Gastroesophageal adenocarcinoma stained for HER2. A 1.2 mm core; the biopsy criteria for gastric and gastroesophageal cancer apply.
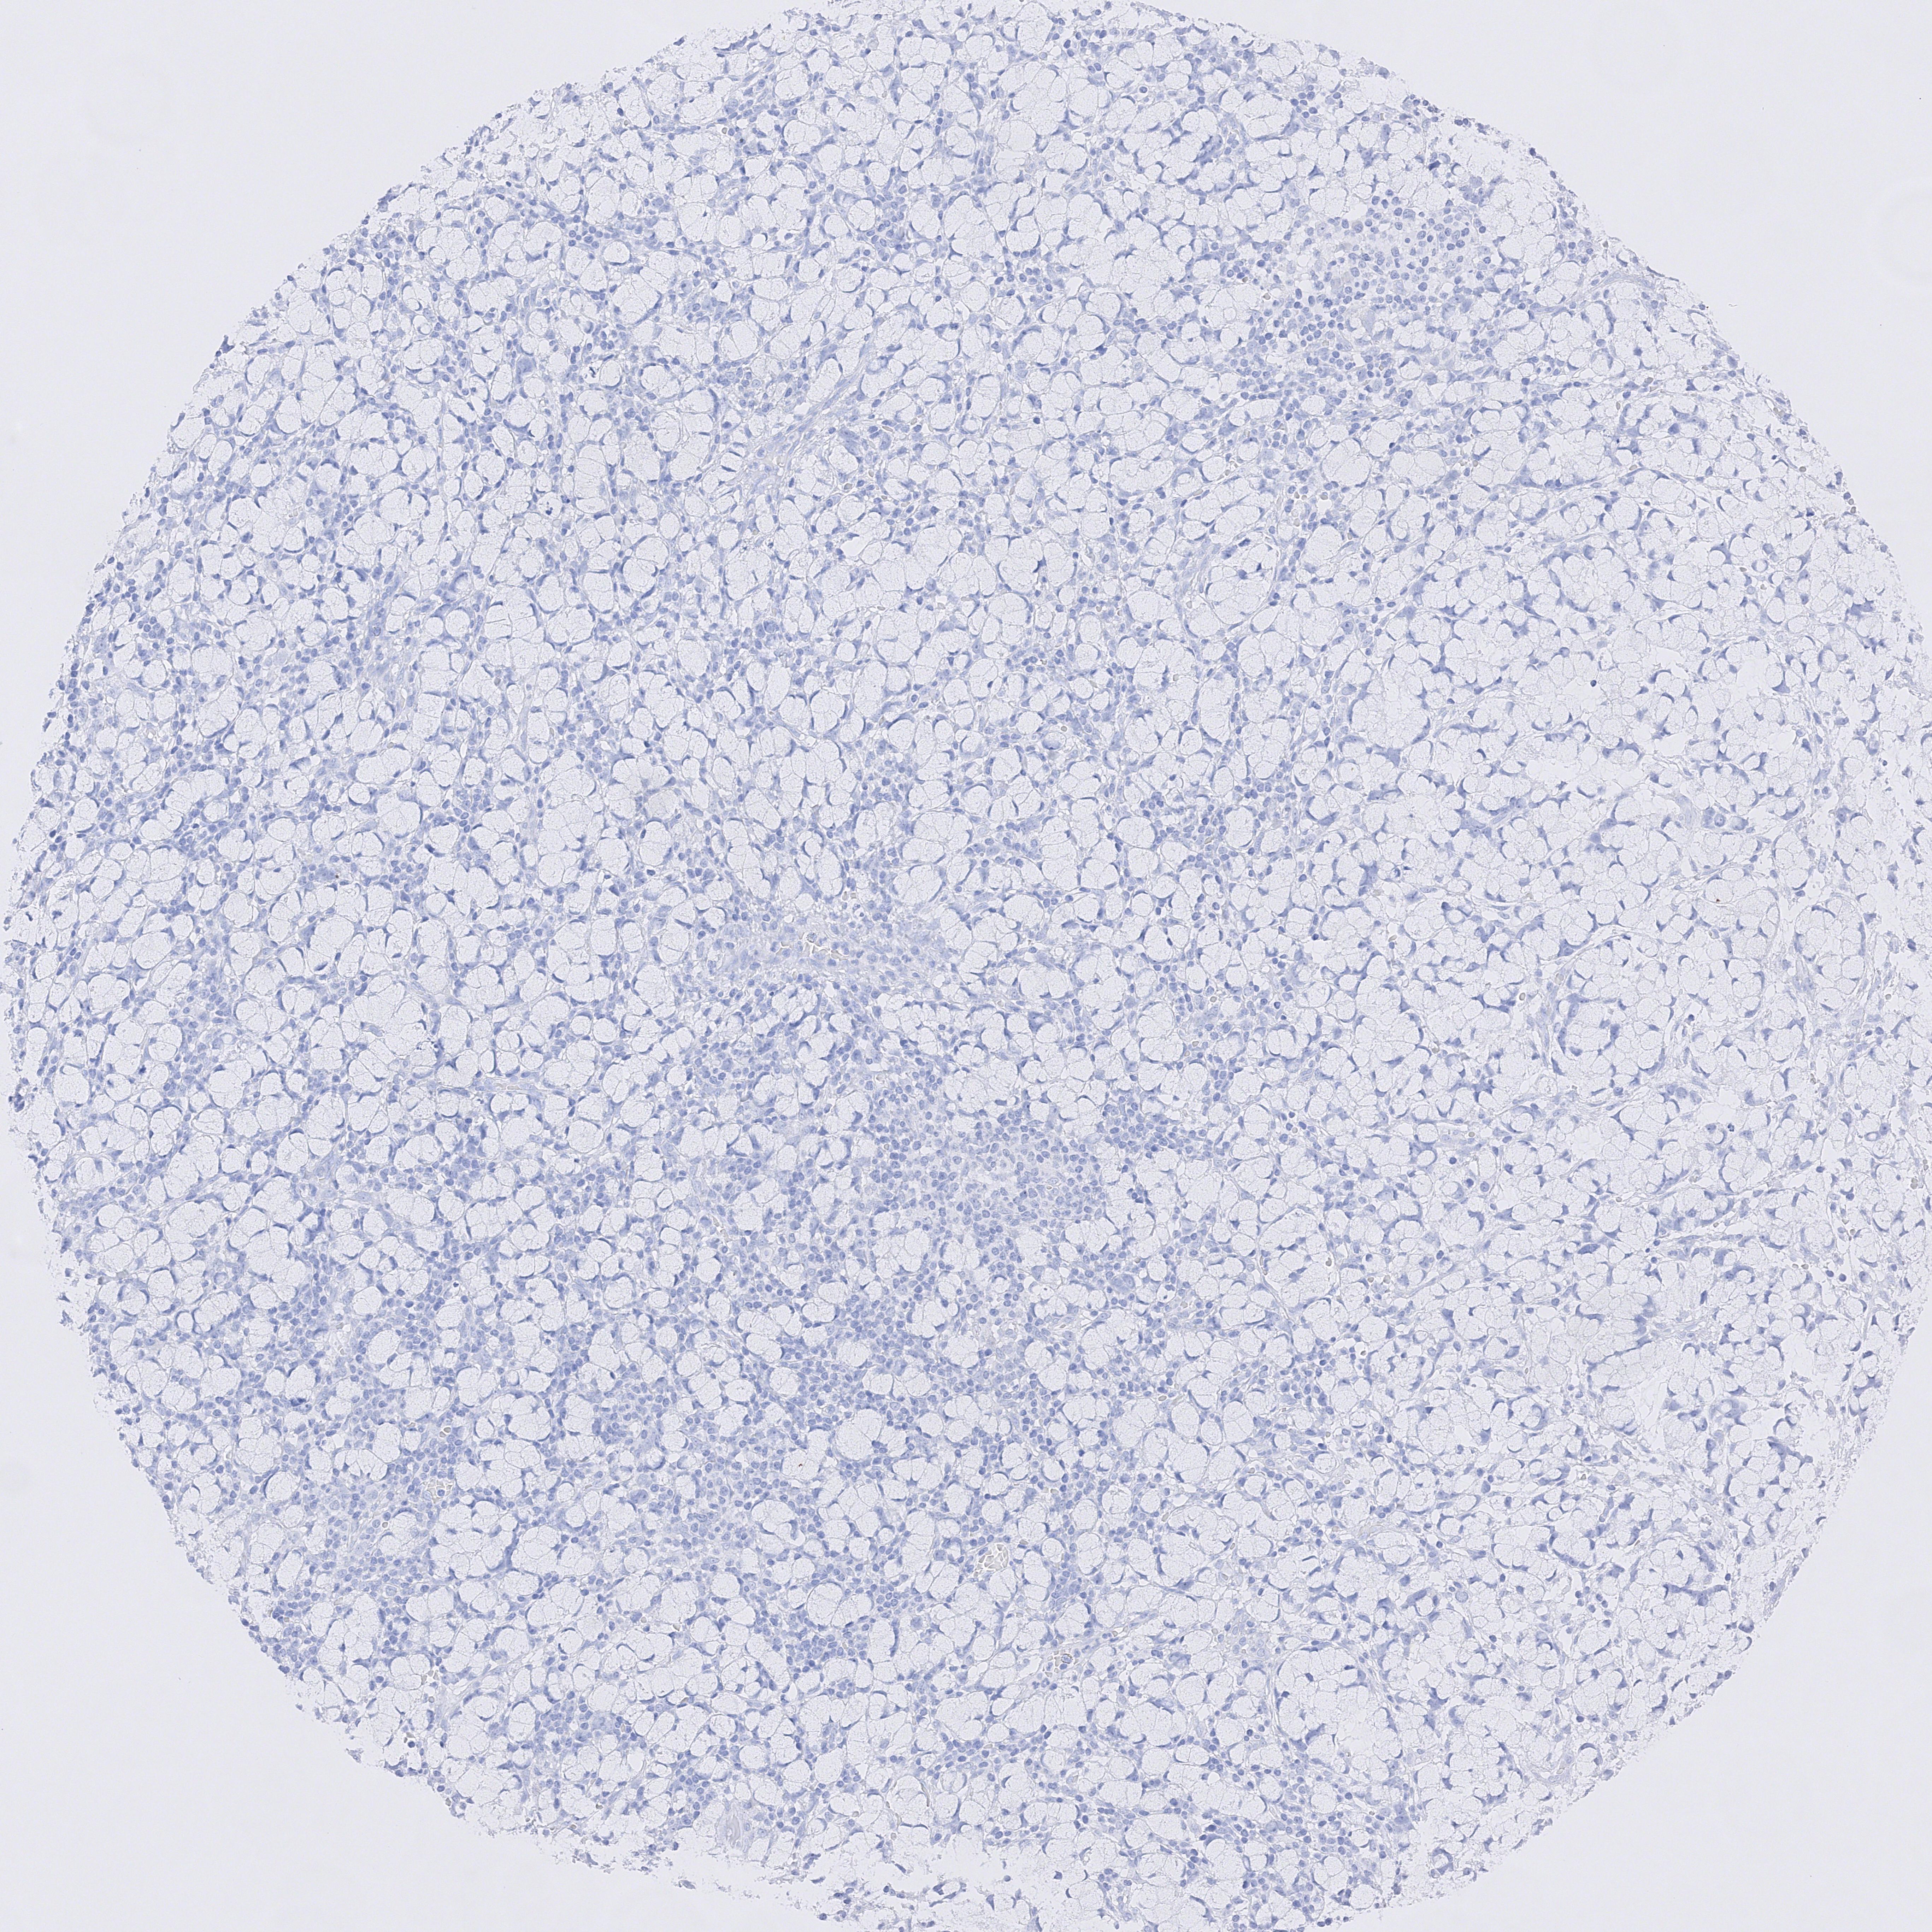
{"her2_status": "negative"}